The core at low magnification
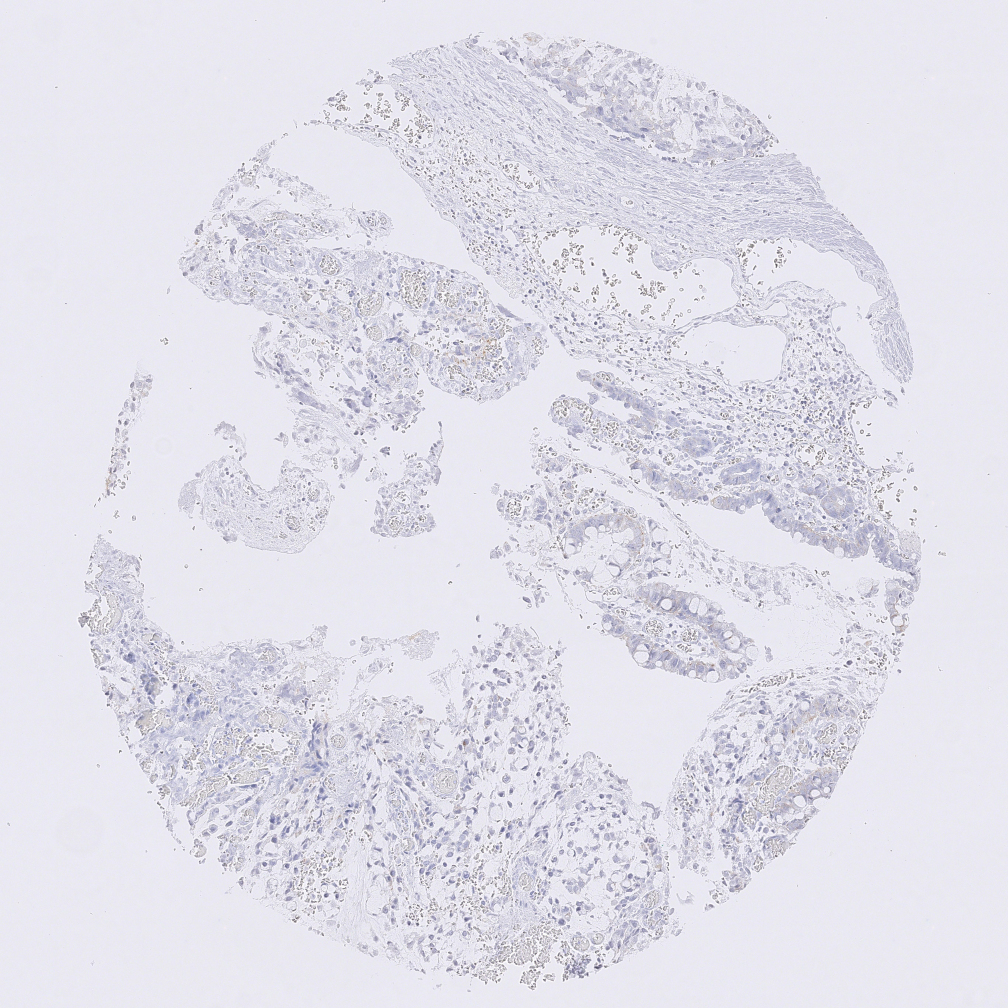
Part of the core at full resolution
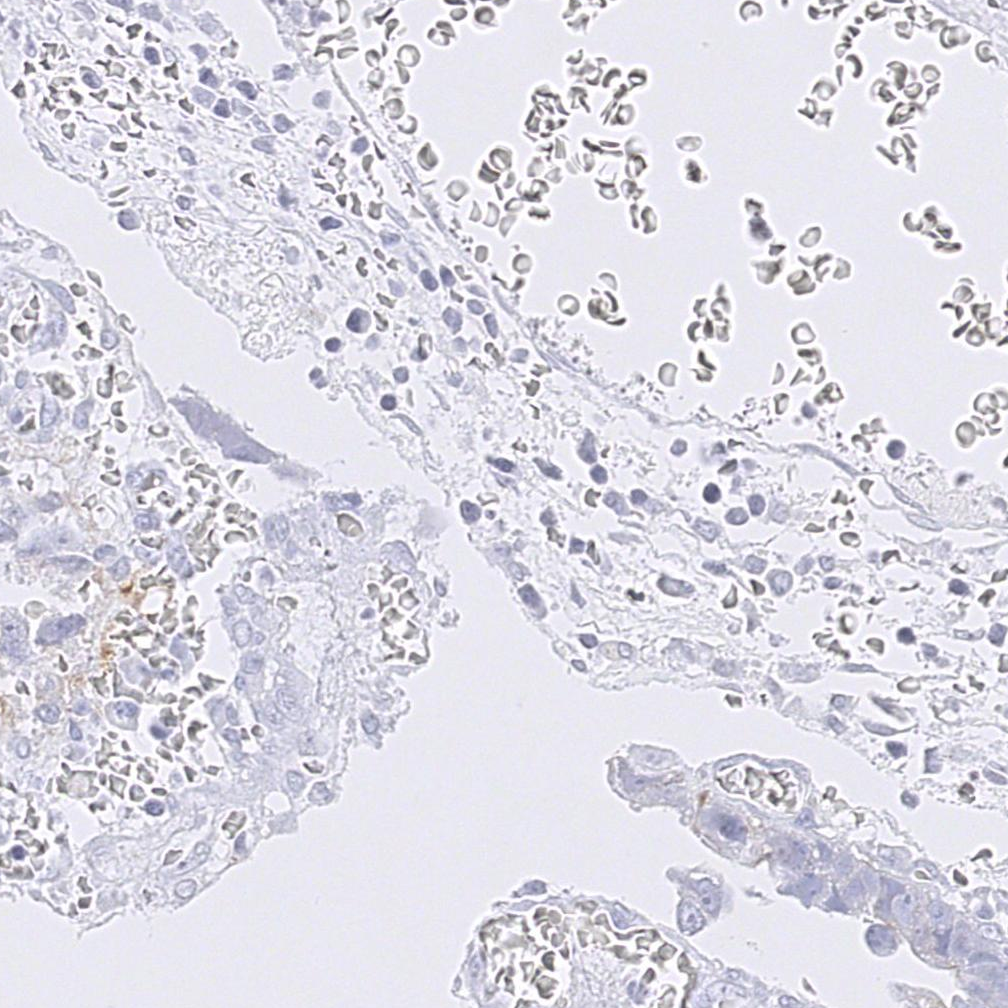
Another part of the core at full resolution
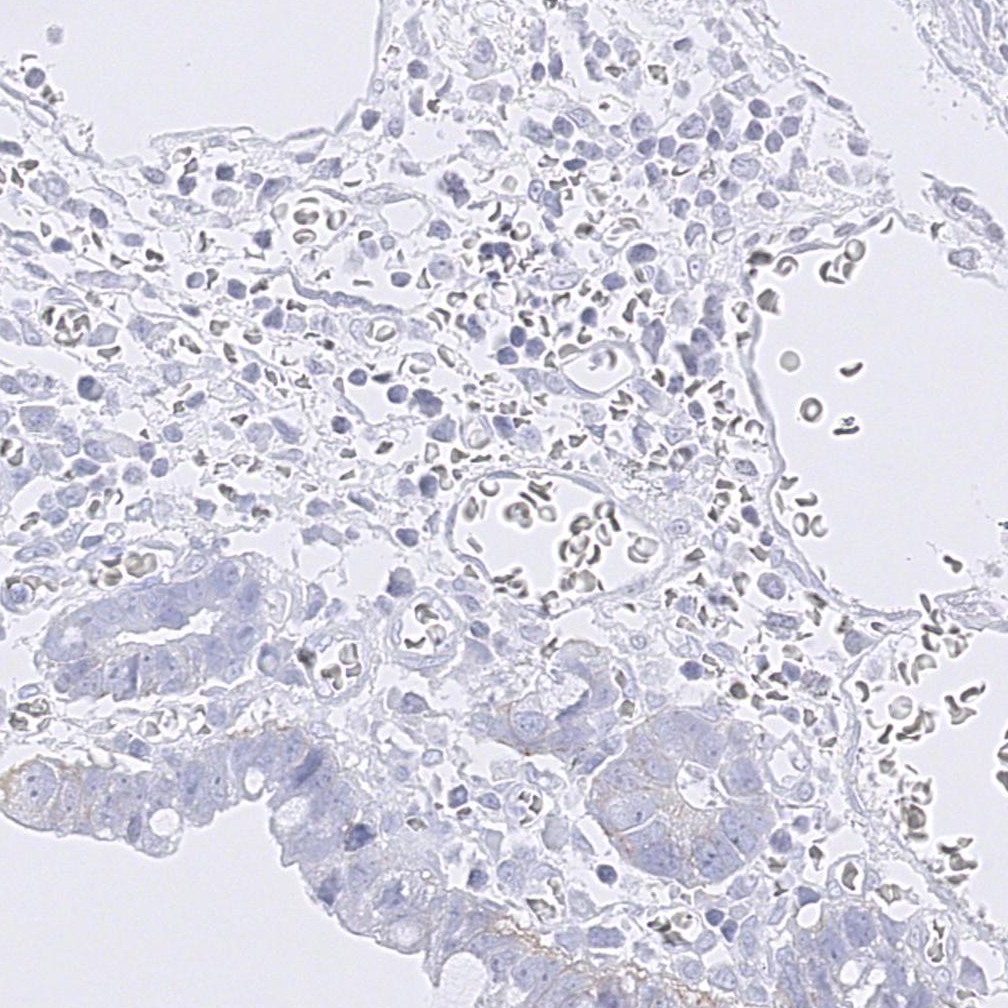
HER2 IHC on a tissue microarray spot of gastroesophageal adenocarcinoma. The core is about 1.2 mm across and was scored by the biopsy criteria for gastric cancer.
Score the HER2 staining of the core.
Negative for HER2 by immunohistochemistry (score 0).